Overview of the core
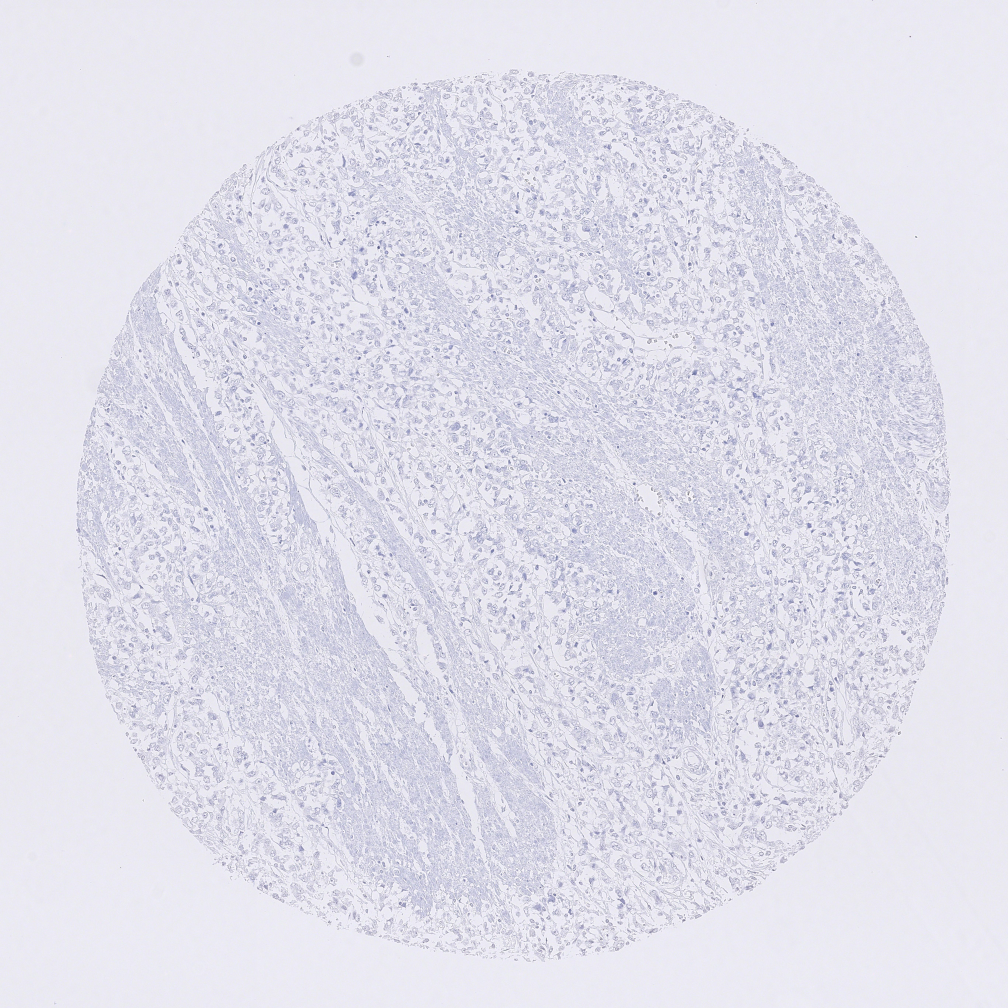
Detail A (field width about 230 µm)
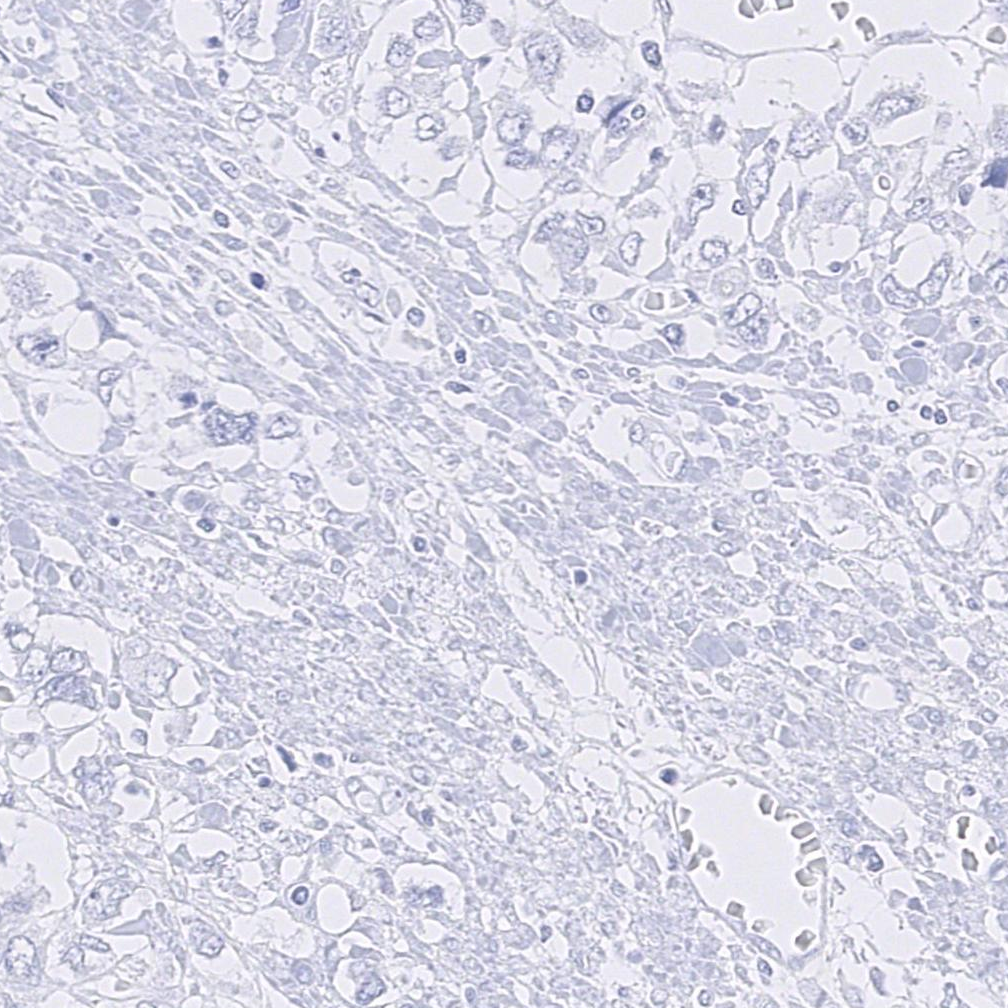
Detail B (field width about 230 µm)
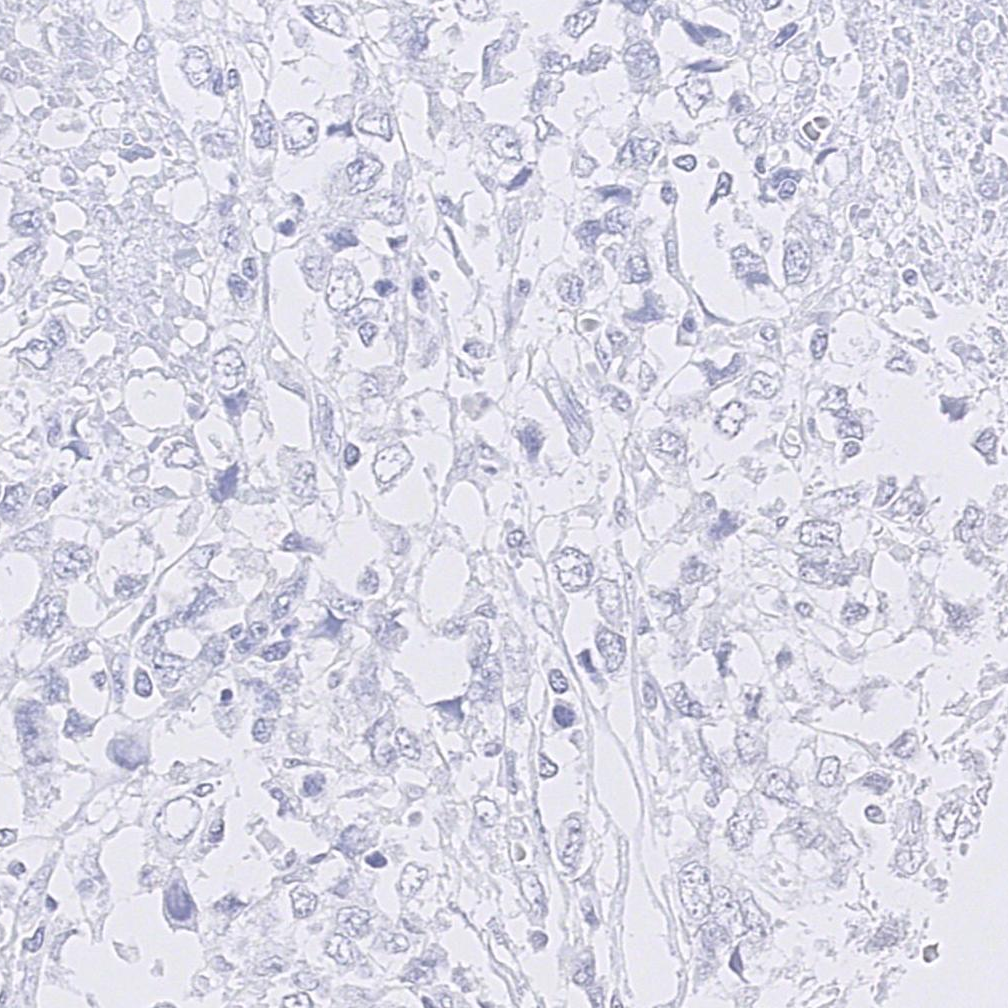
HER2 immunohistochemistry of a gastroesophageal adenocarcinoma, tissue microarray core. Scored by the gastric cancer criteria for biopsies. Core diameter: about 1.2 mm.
{"her2_score": "0", "interpretation": "negative"}